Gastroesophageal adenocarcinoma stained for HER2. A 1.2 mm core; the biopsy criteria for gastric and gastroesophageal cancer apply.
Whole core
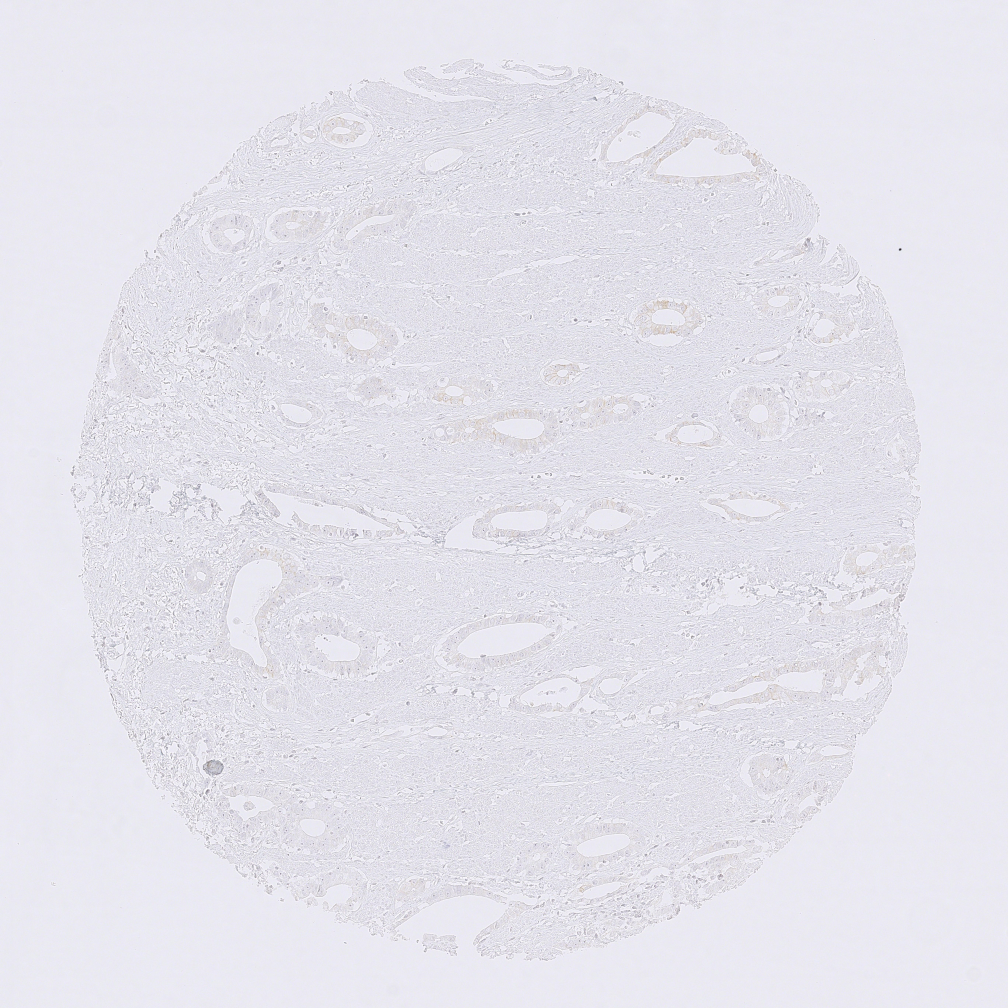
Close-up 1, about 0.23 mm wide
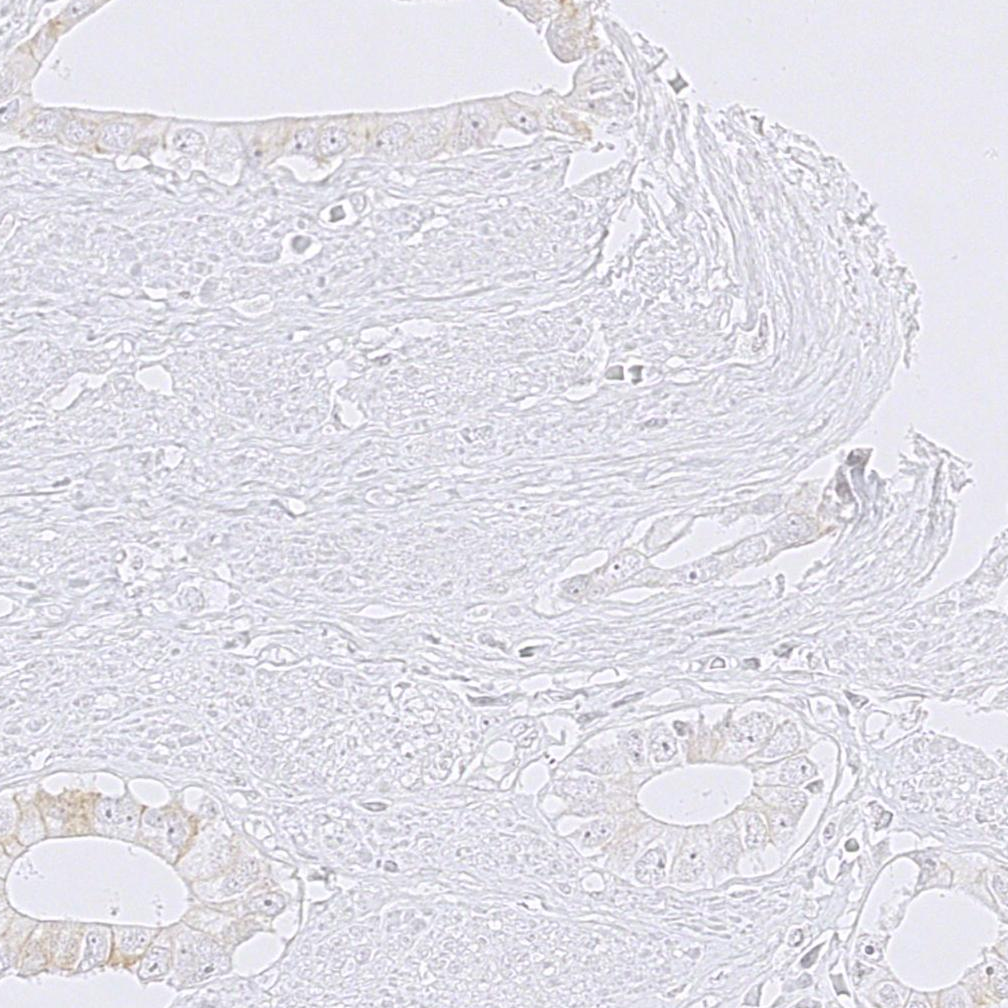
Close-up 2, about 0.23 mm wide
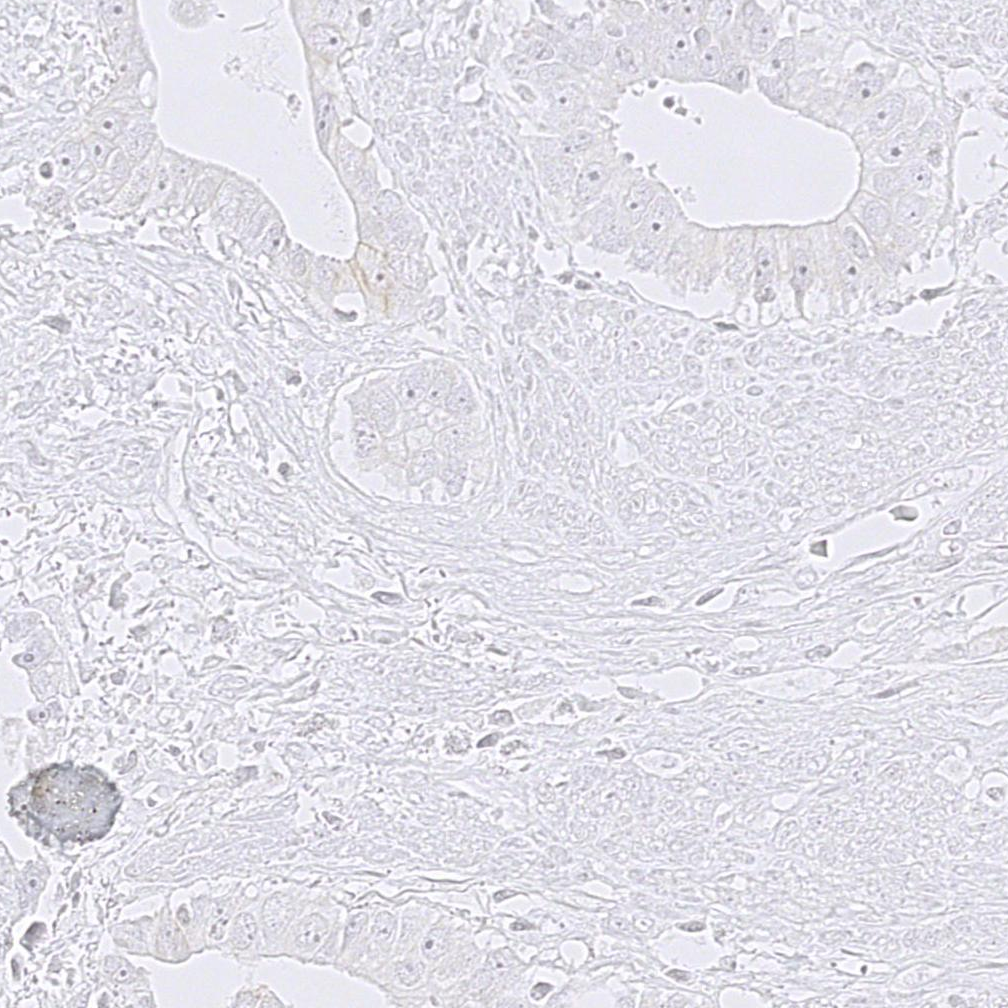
HER2 score 0, negative.